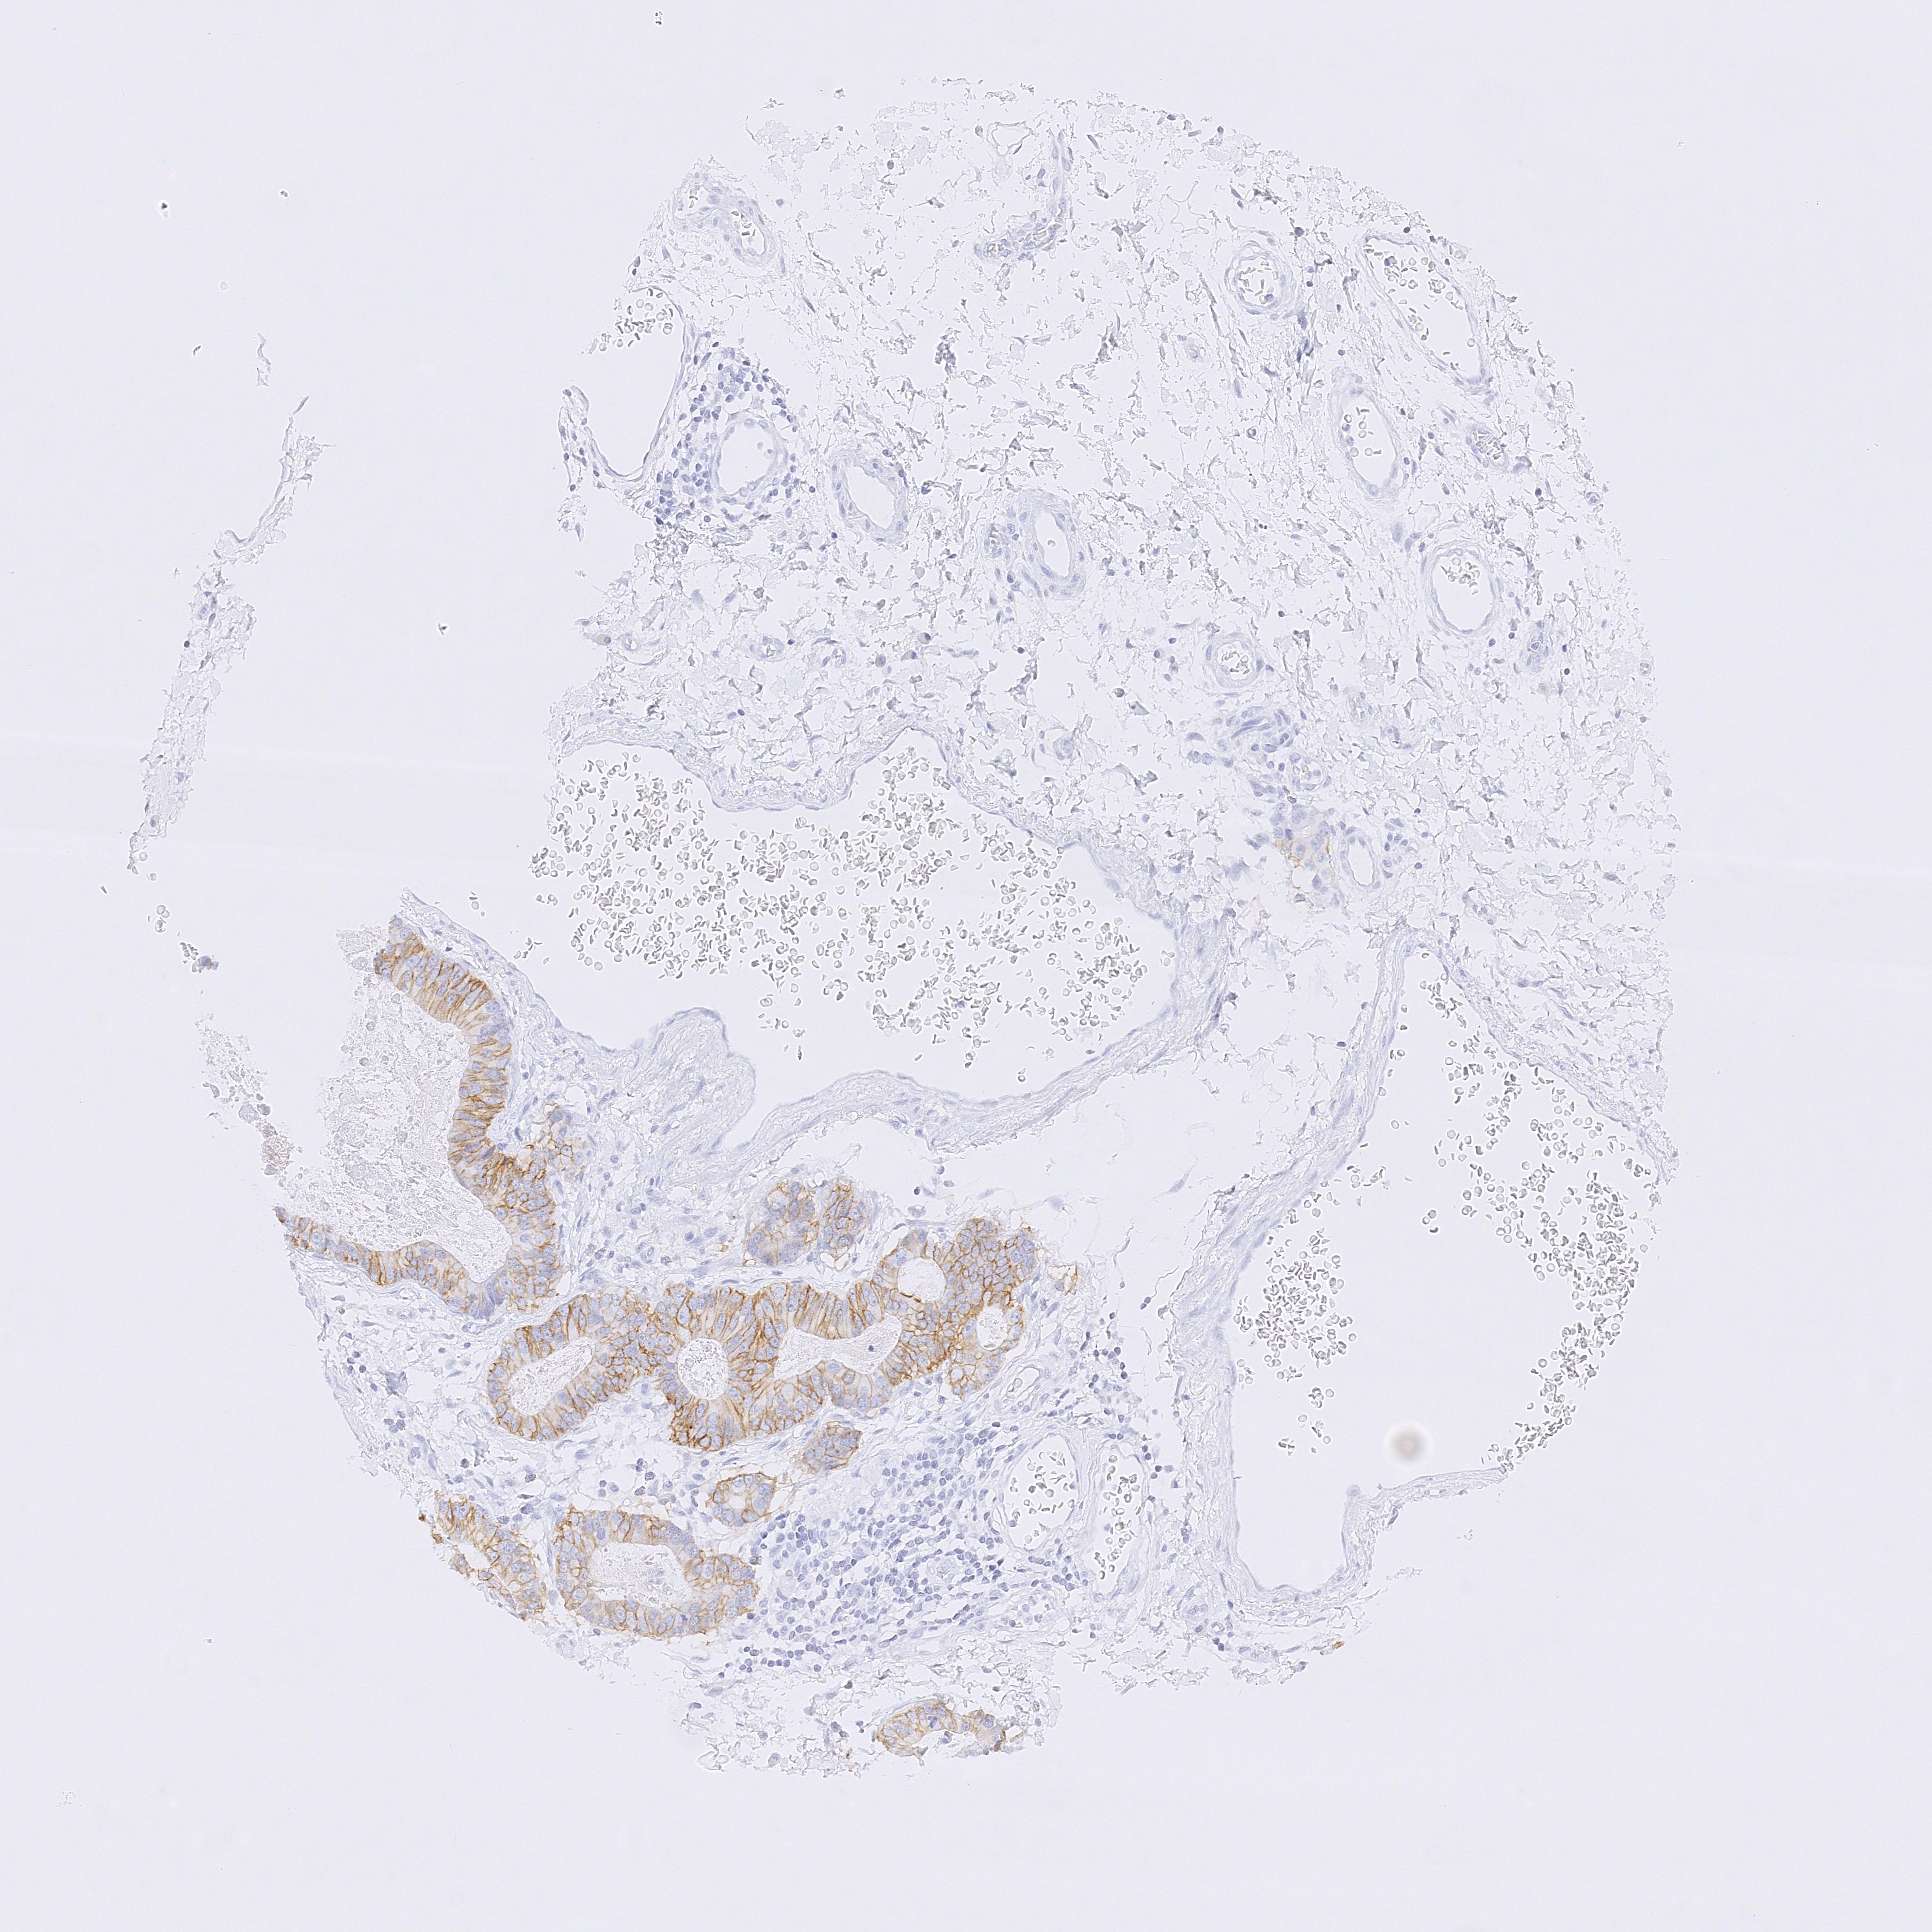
HER2 immunohistochemistry of a gastroesophageal adenocarcinoma, tissue microarray core.
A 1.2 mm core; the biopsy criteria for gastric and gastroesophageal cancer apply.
IHC score: 2+
Interpretation: equivocal
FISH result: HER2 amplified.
Final HER2 status: positive.